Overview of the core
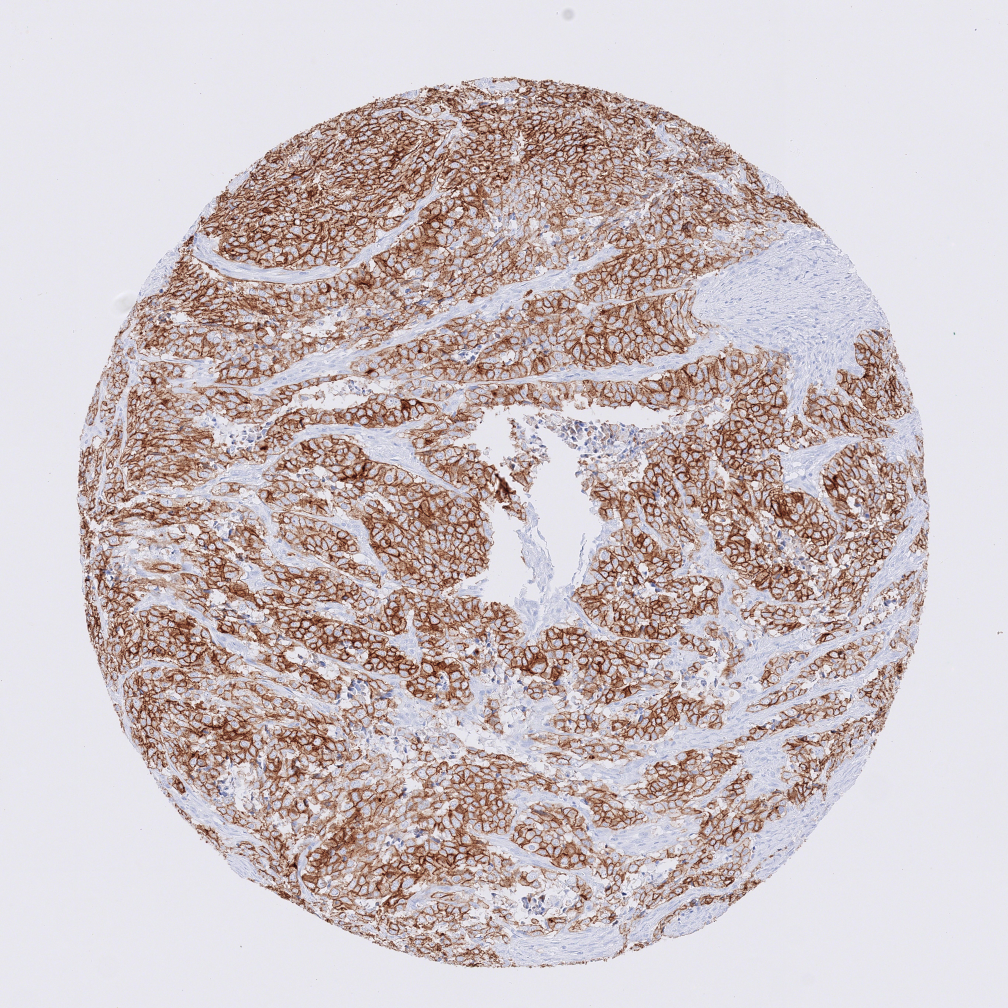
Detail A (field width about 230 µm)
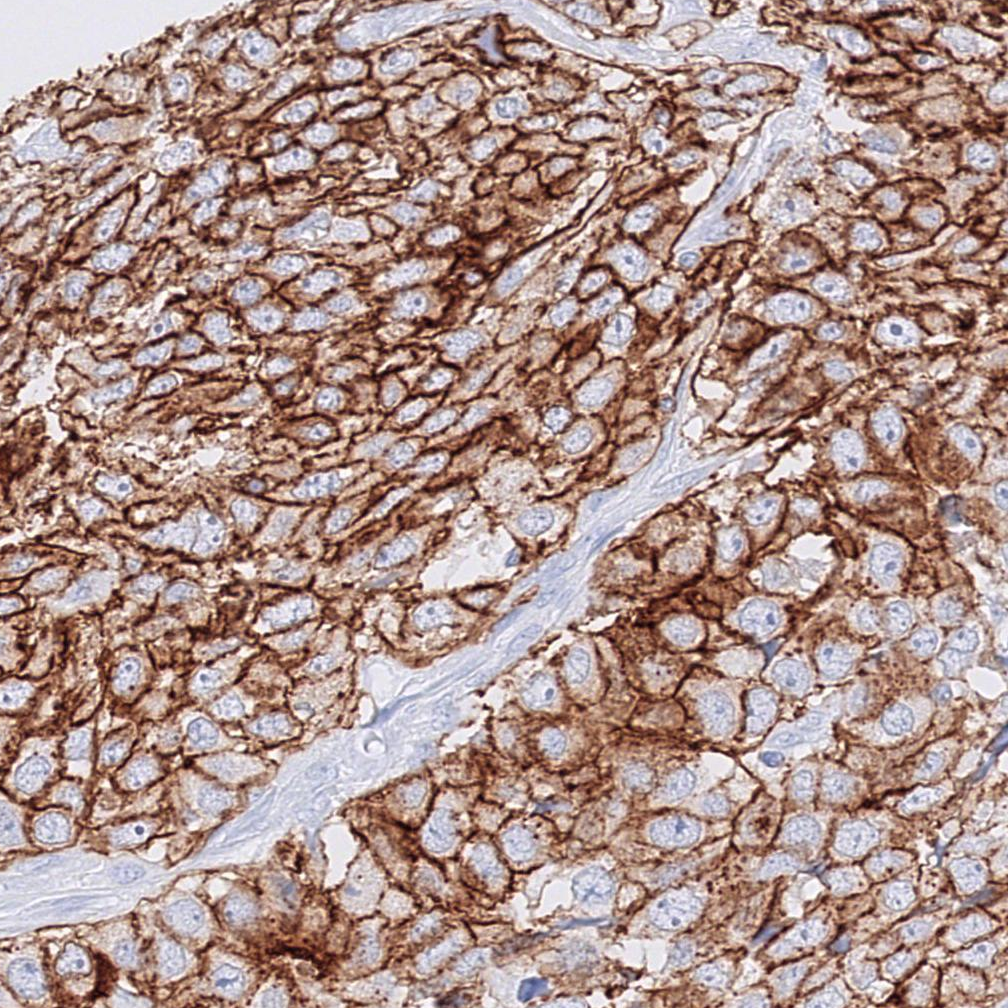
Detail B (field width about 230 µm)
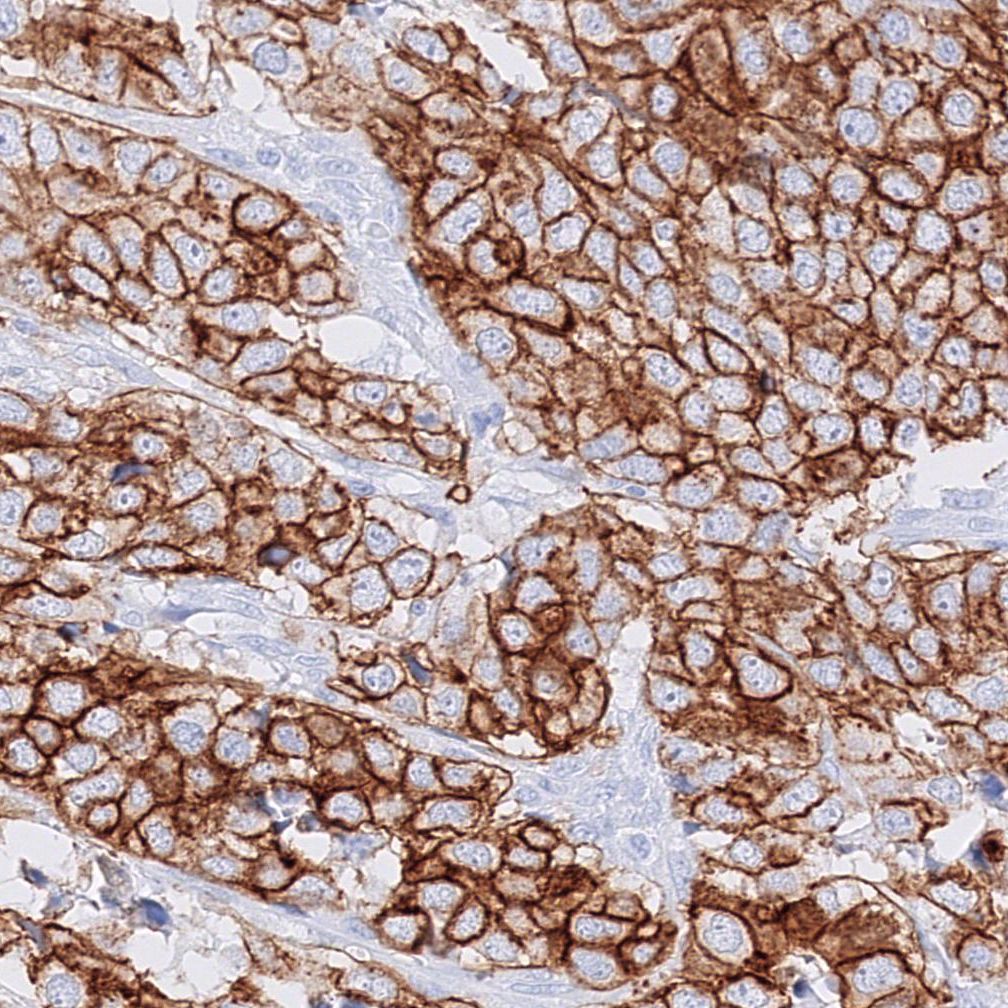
HER2 immunohistochemistry of a gastroesophageal adenocarcinoma, tissue microarray core.
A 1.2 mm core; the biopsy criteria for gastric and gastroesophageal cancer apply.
Positive for HER2 by immunohistochemistry (score 3+).